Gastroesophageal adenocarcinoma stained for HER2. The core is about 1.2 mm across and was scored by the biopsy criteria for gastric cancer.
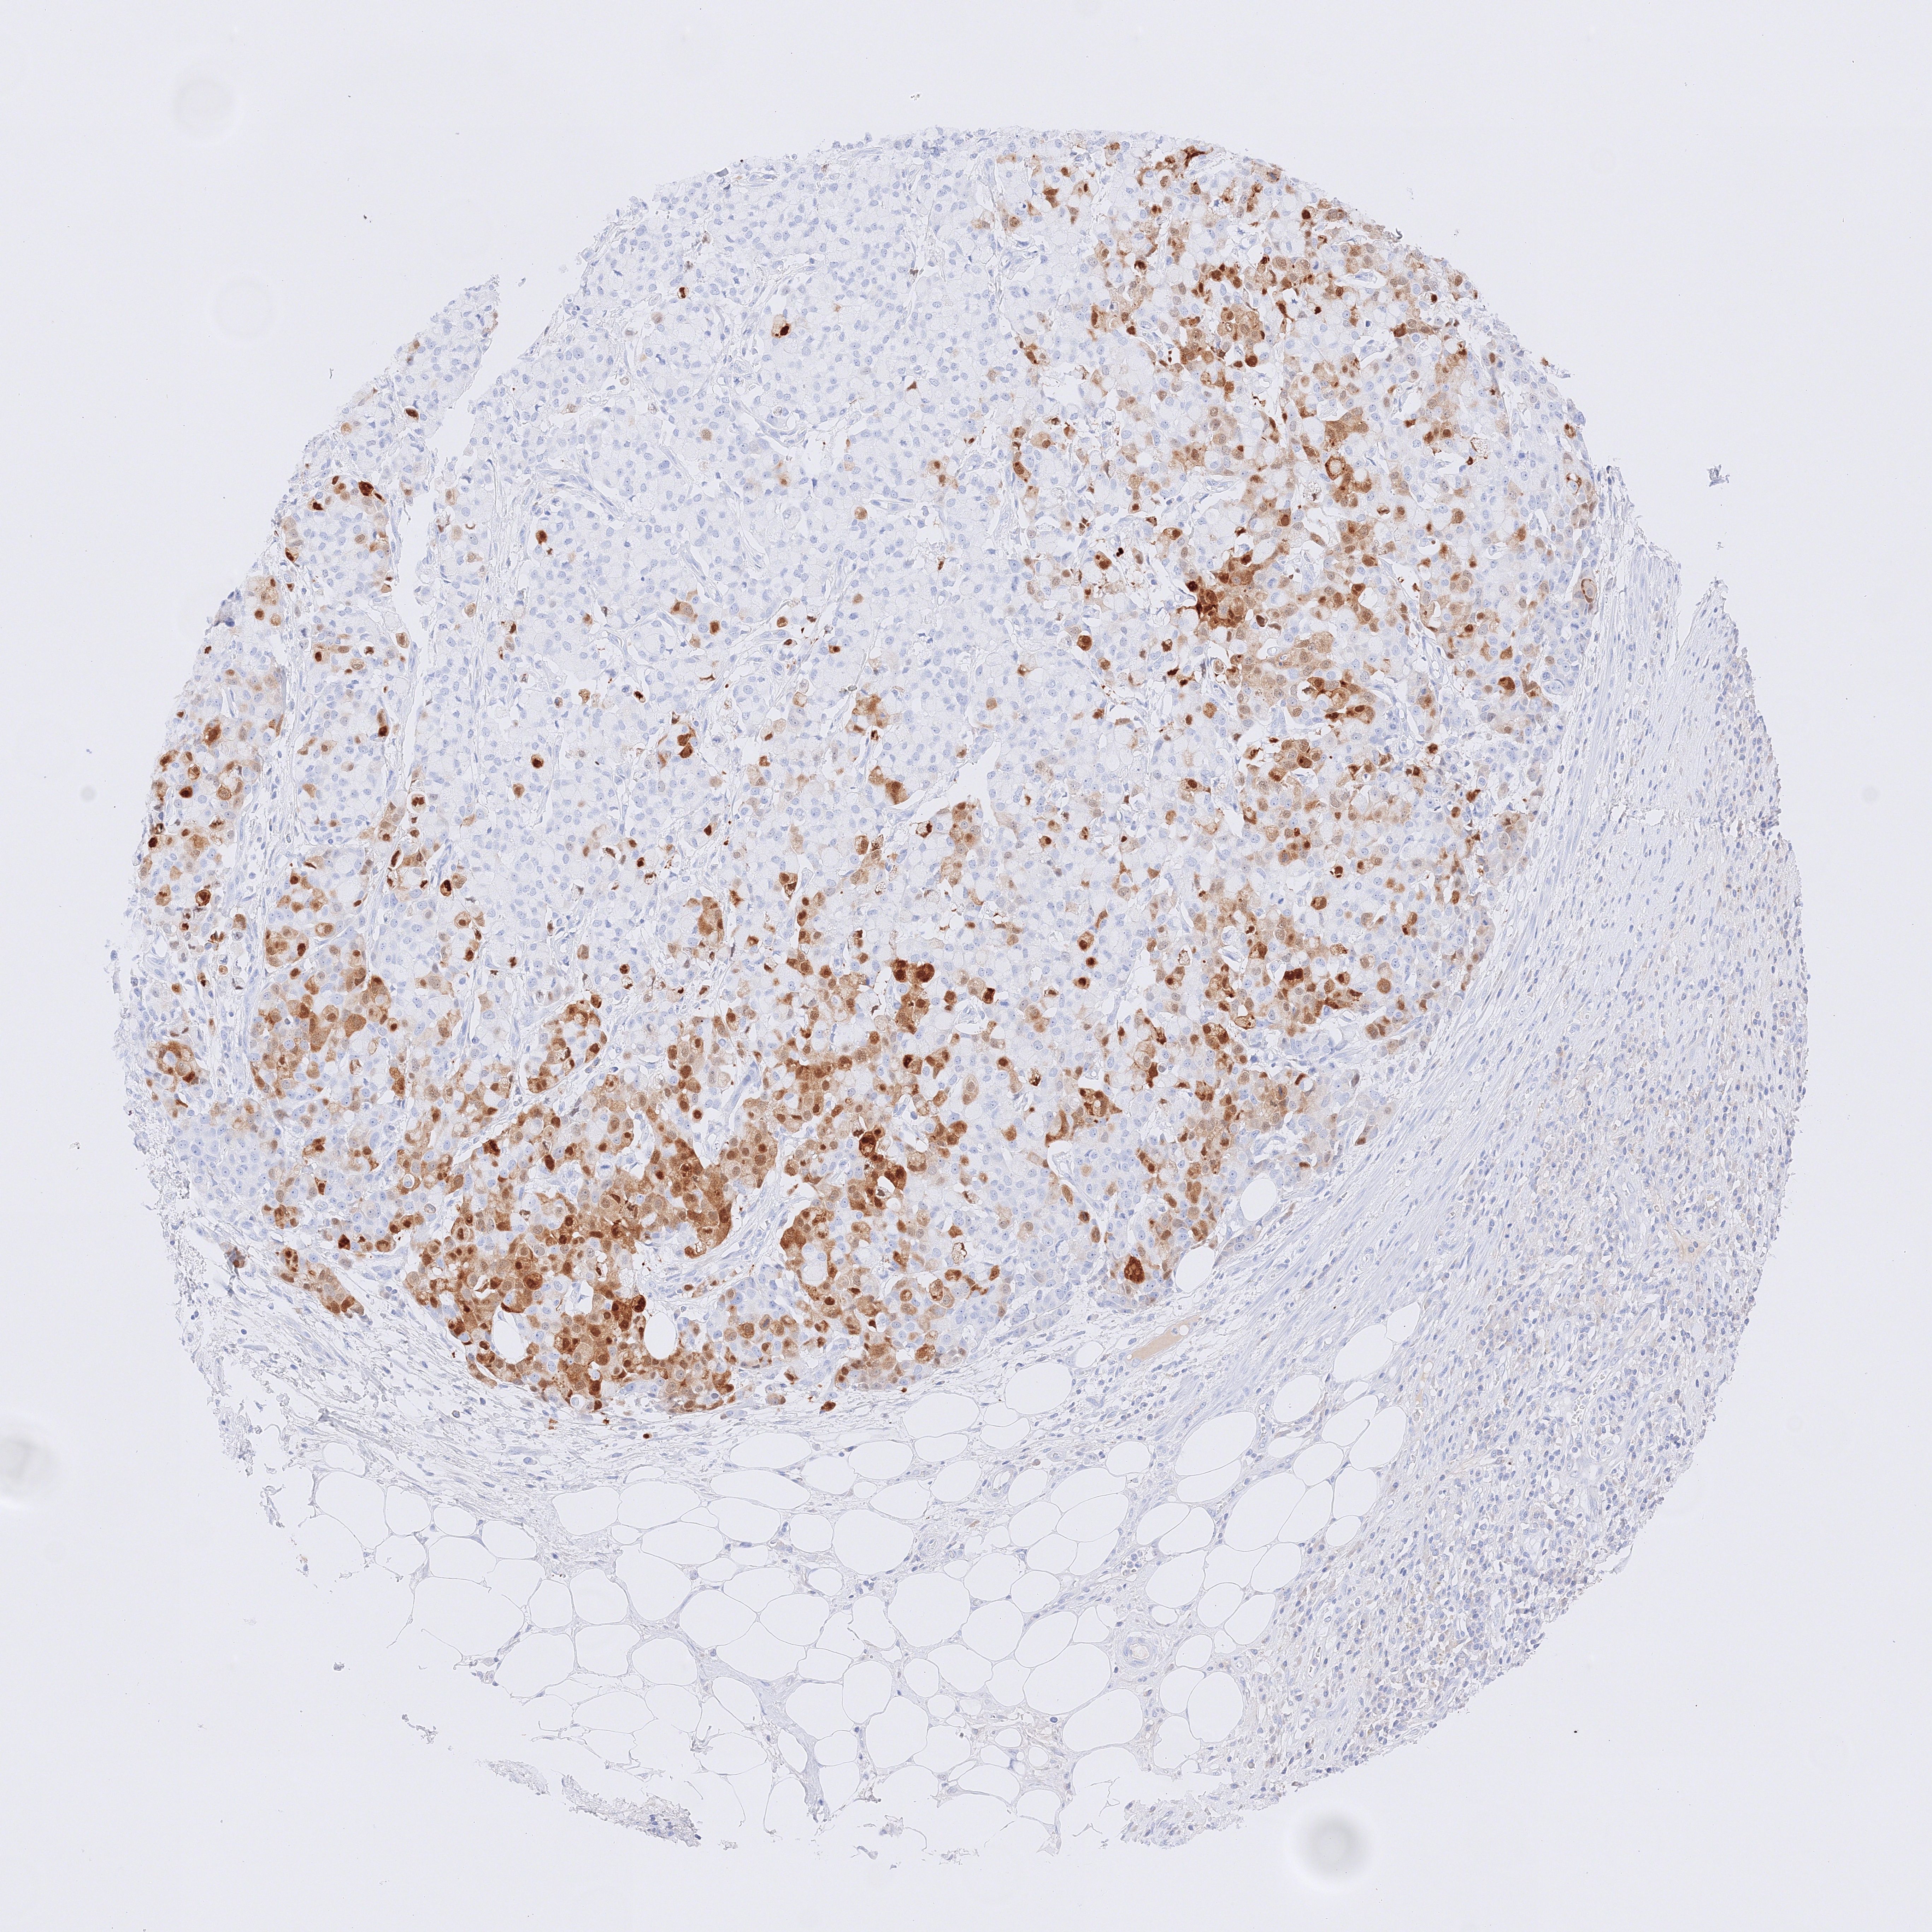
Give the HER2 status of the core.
HER2 status: negative.